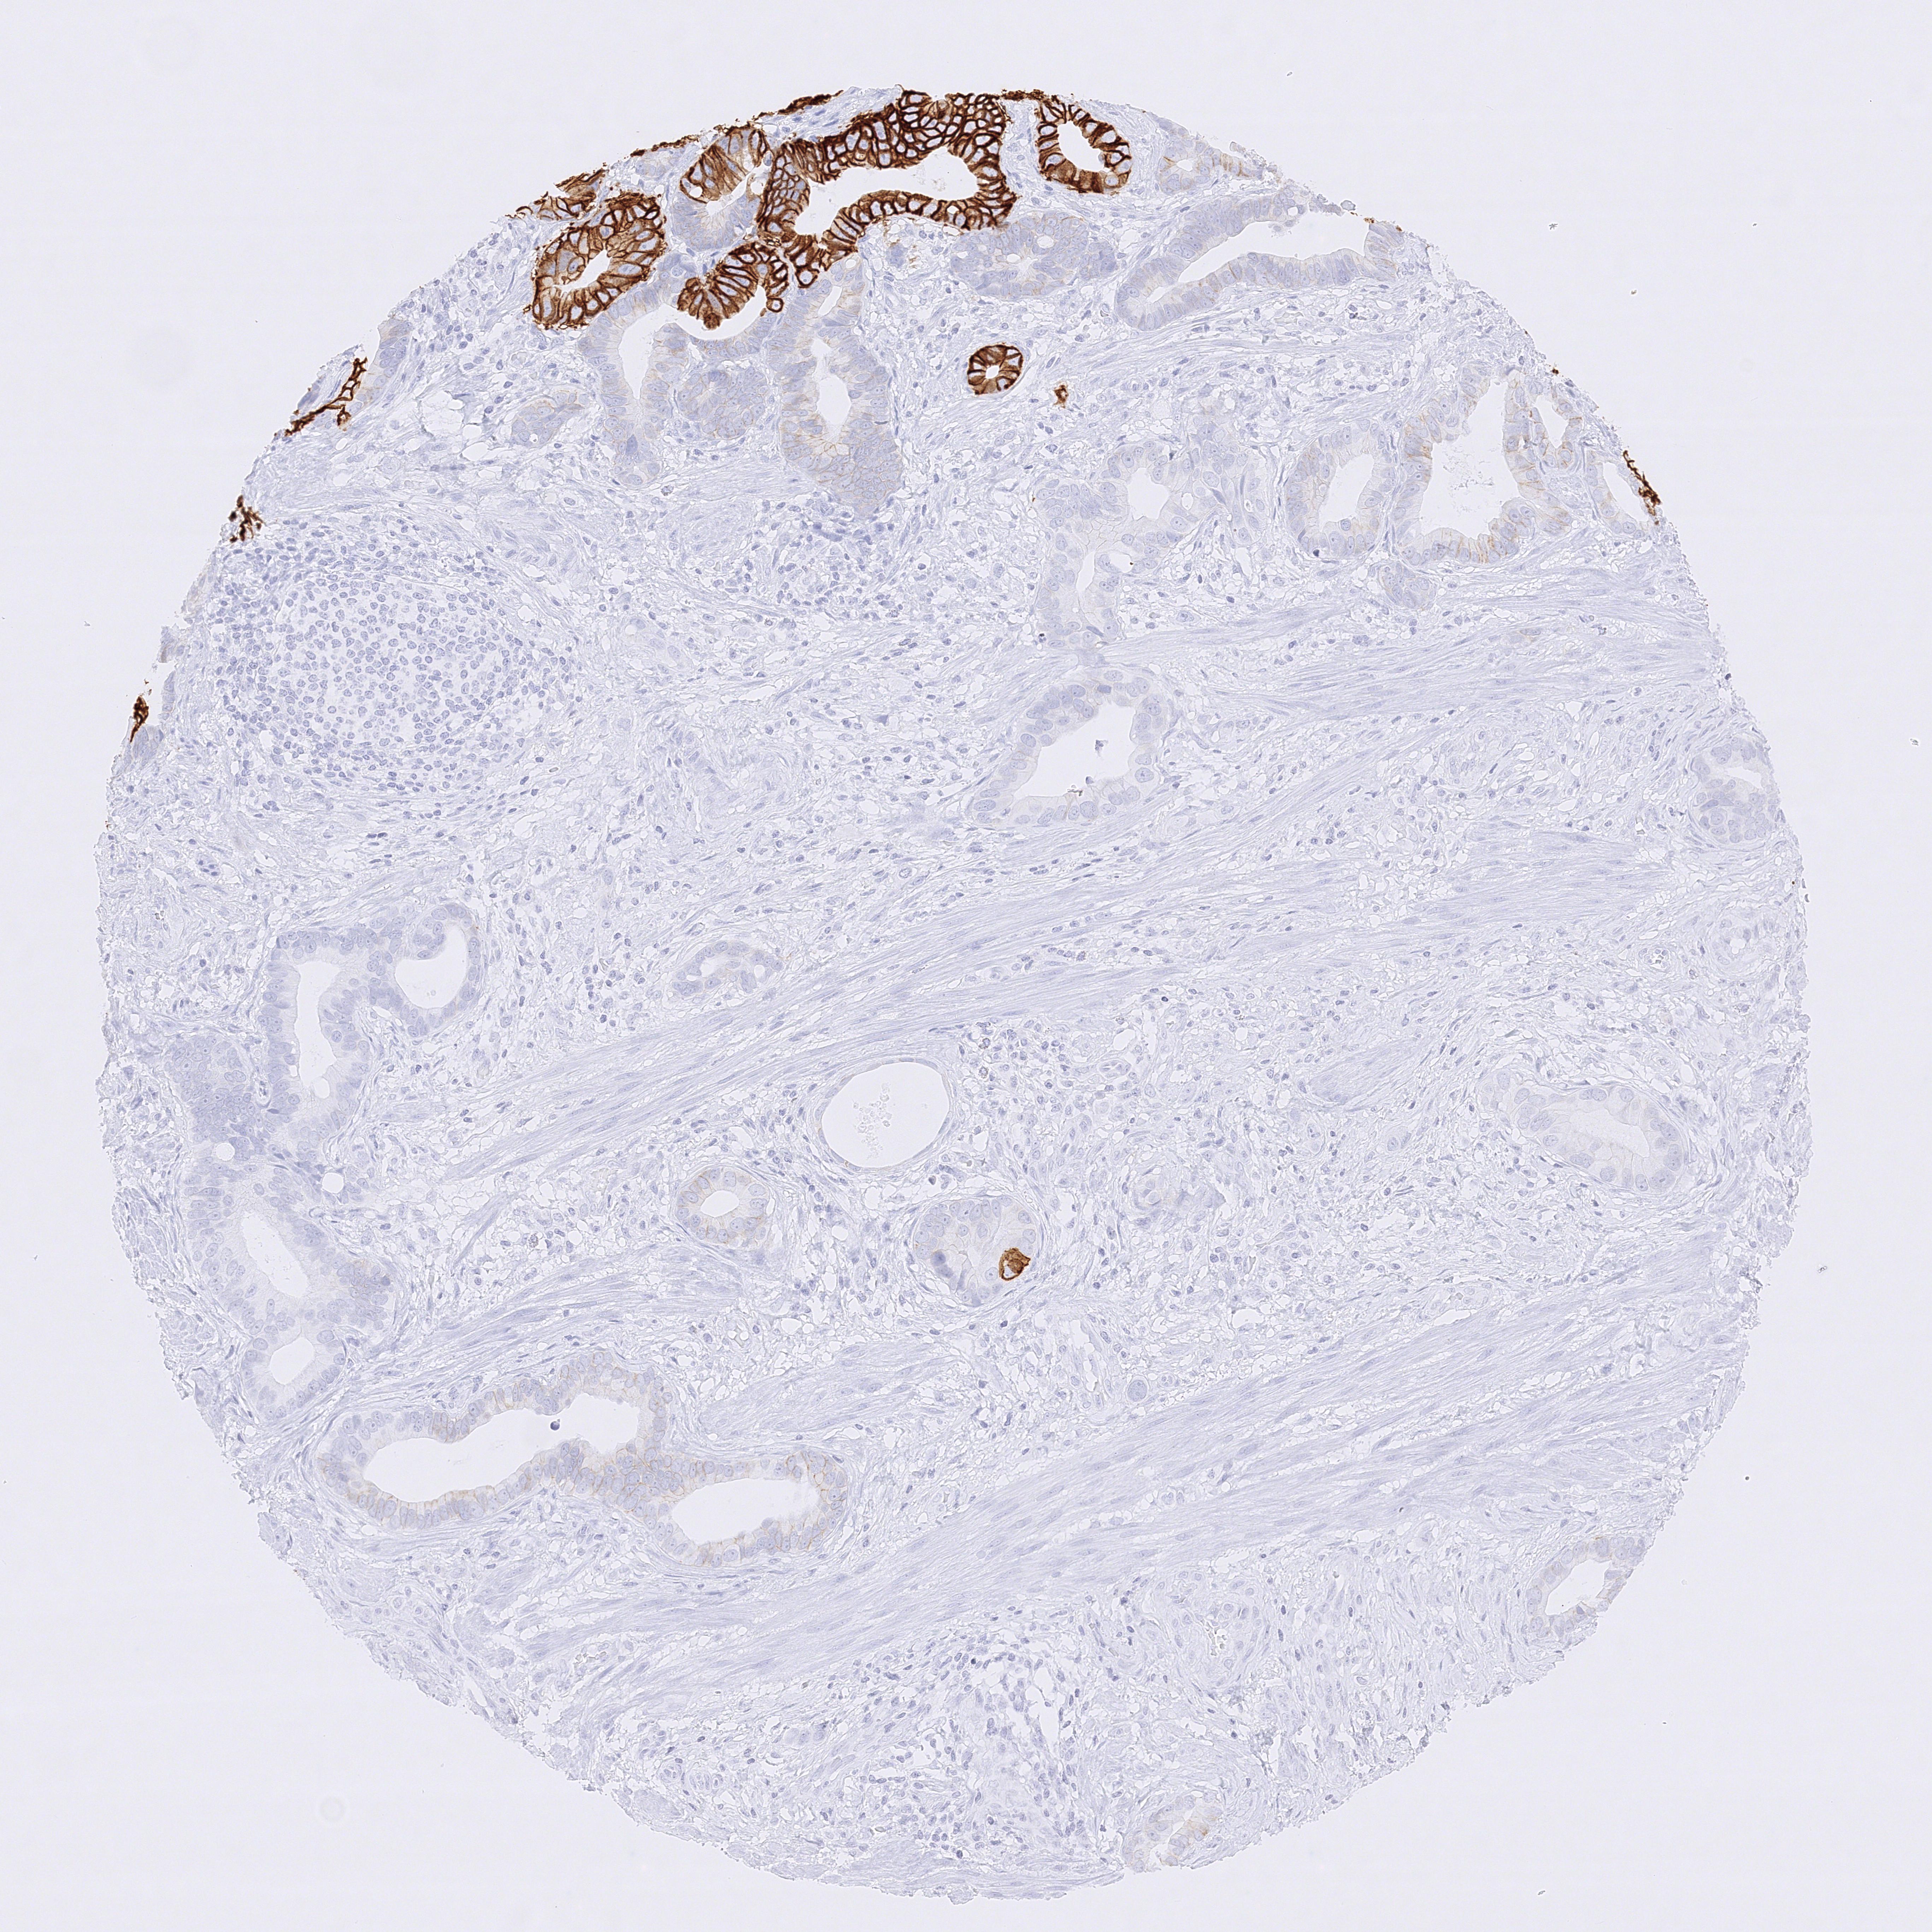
Tissue core of gastroesophageal adenocarcinoma, HER2 immunostain.
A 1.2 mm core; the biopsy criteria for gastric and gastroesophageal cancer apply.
Positive for HER2 by immunohistochemistry (score 3+).